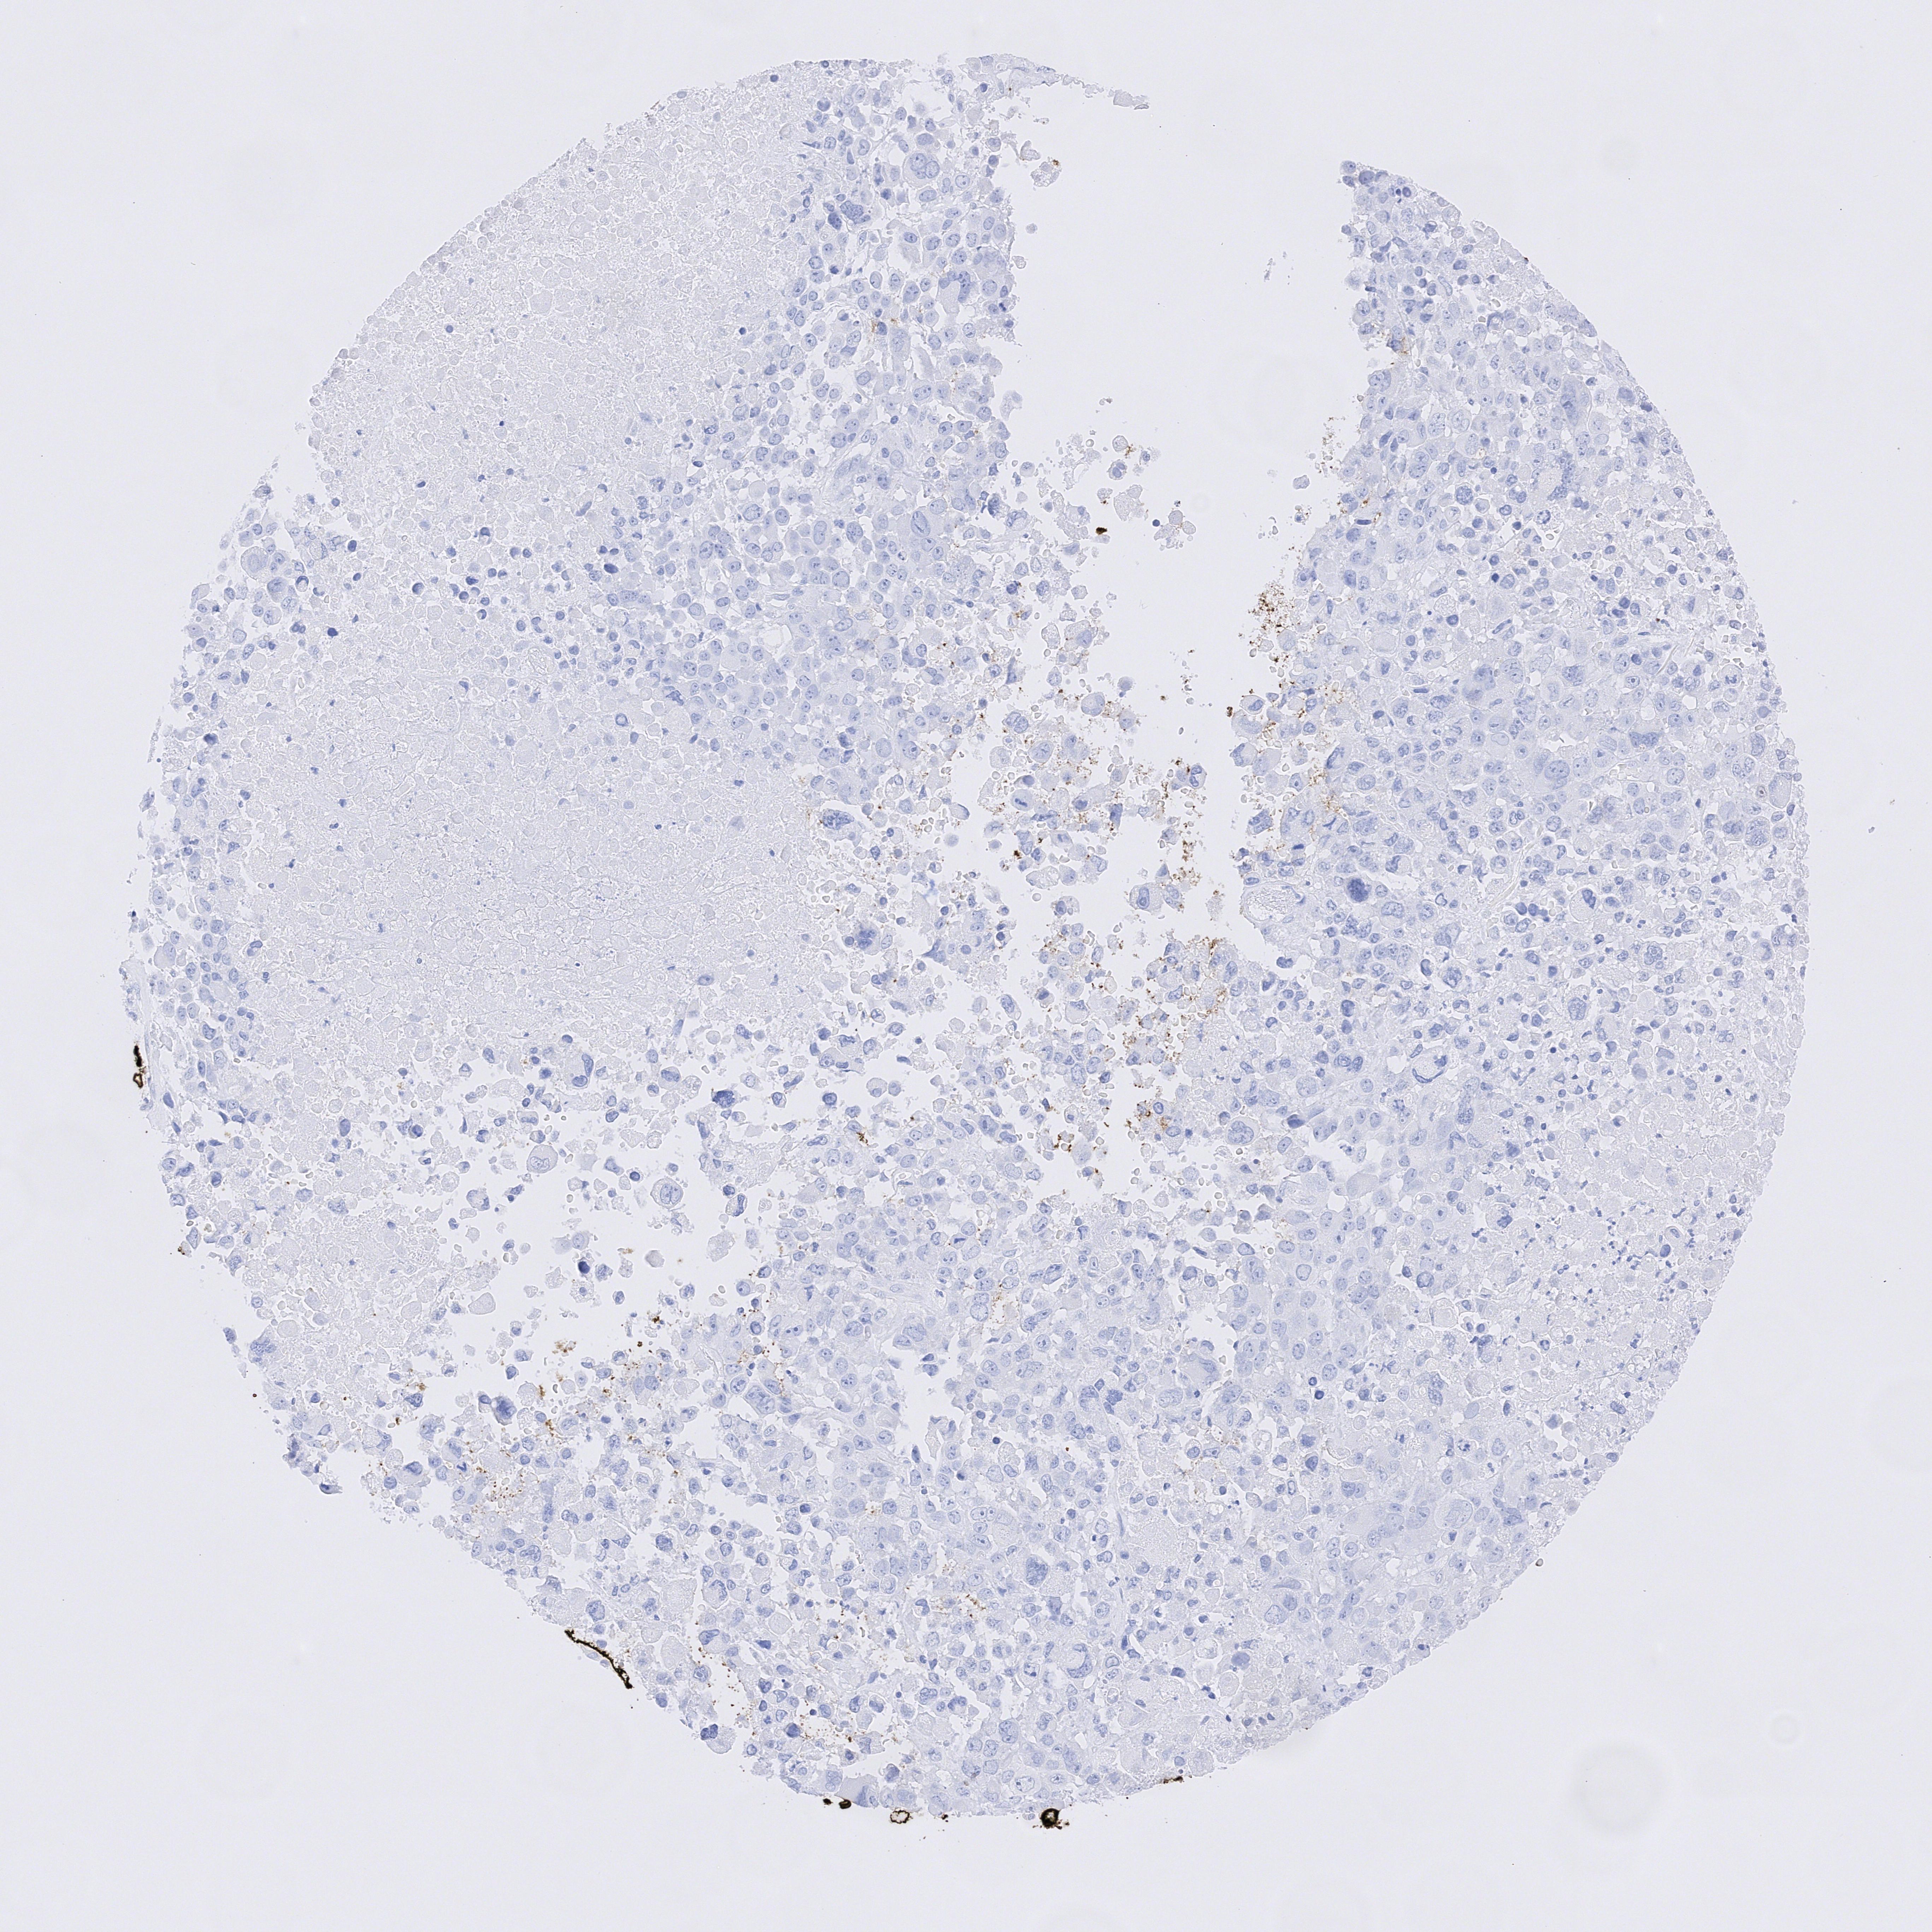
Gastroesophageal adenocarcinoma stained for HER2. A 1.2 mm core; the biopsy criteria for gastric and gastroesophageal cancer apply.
This core's HER2 status is negative.